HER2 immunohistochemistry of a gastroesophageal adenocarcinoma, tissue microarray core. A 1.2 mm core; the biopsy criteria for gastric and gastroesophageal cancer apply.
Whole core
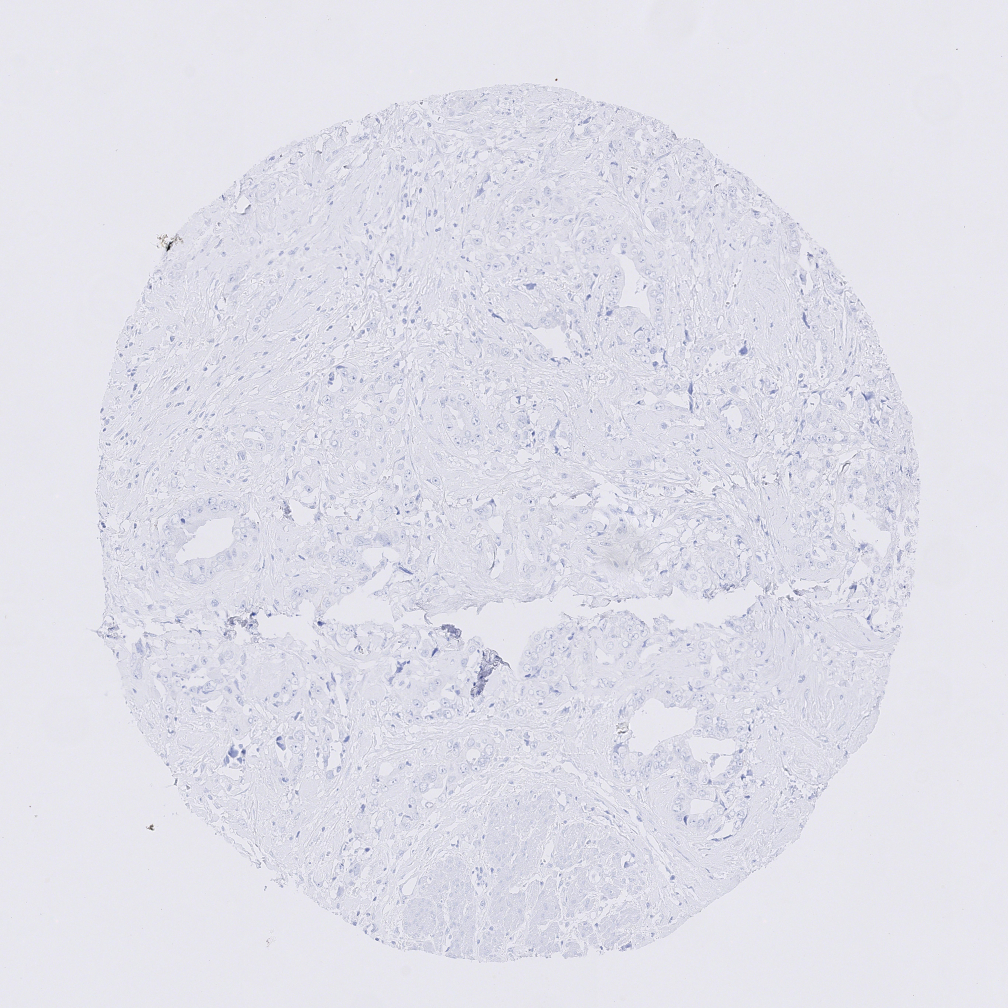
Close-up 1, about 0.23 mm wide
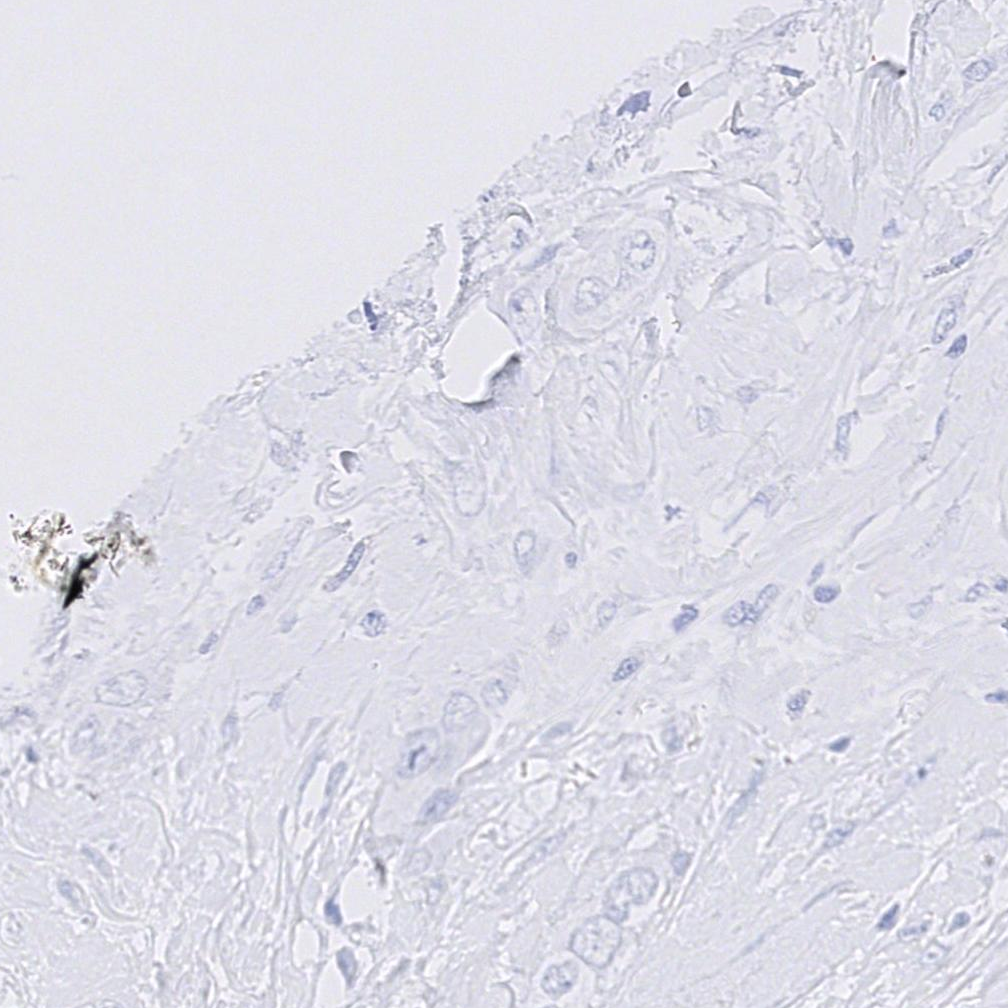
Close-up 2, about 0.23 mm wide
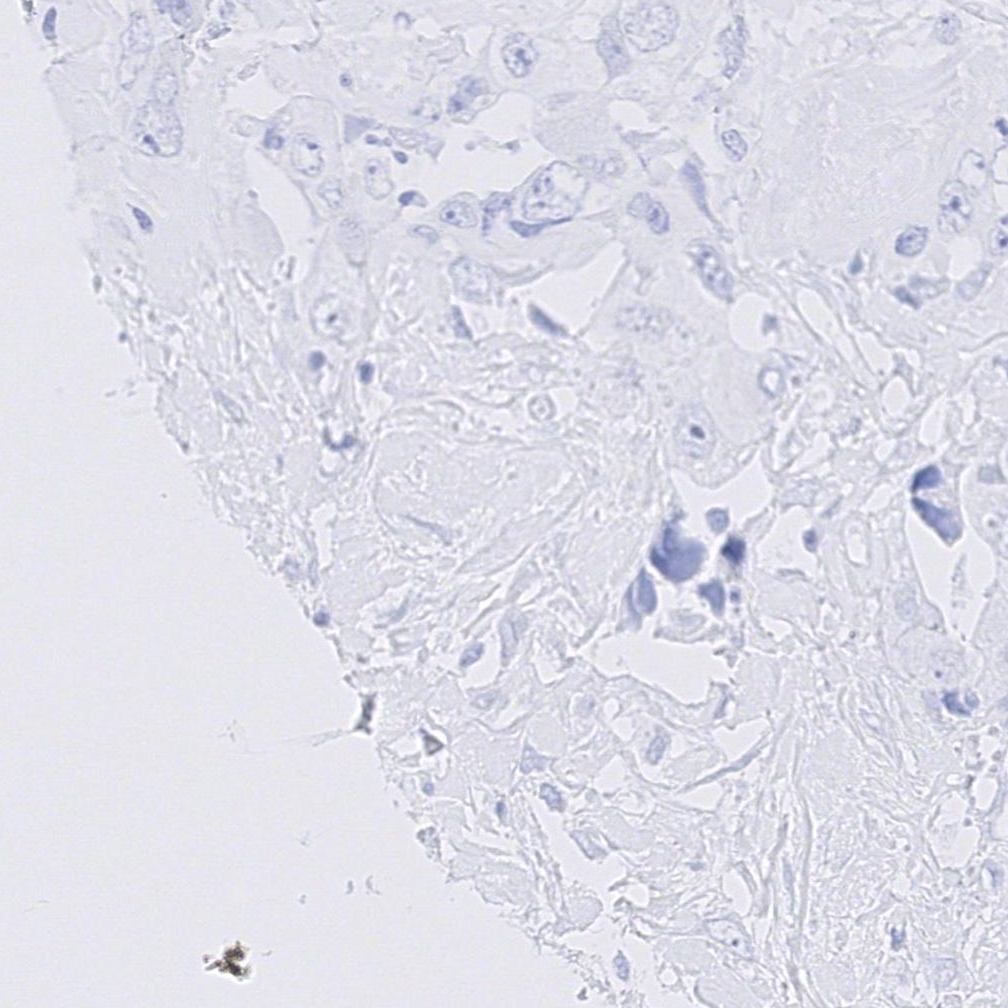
HER2 score: 0
Interpretation: negative